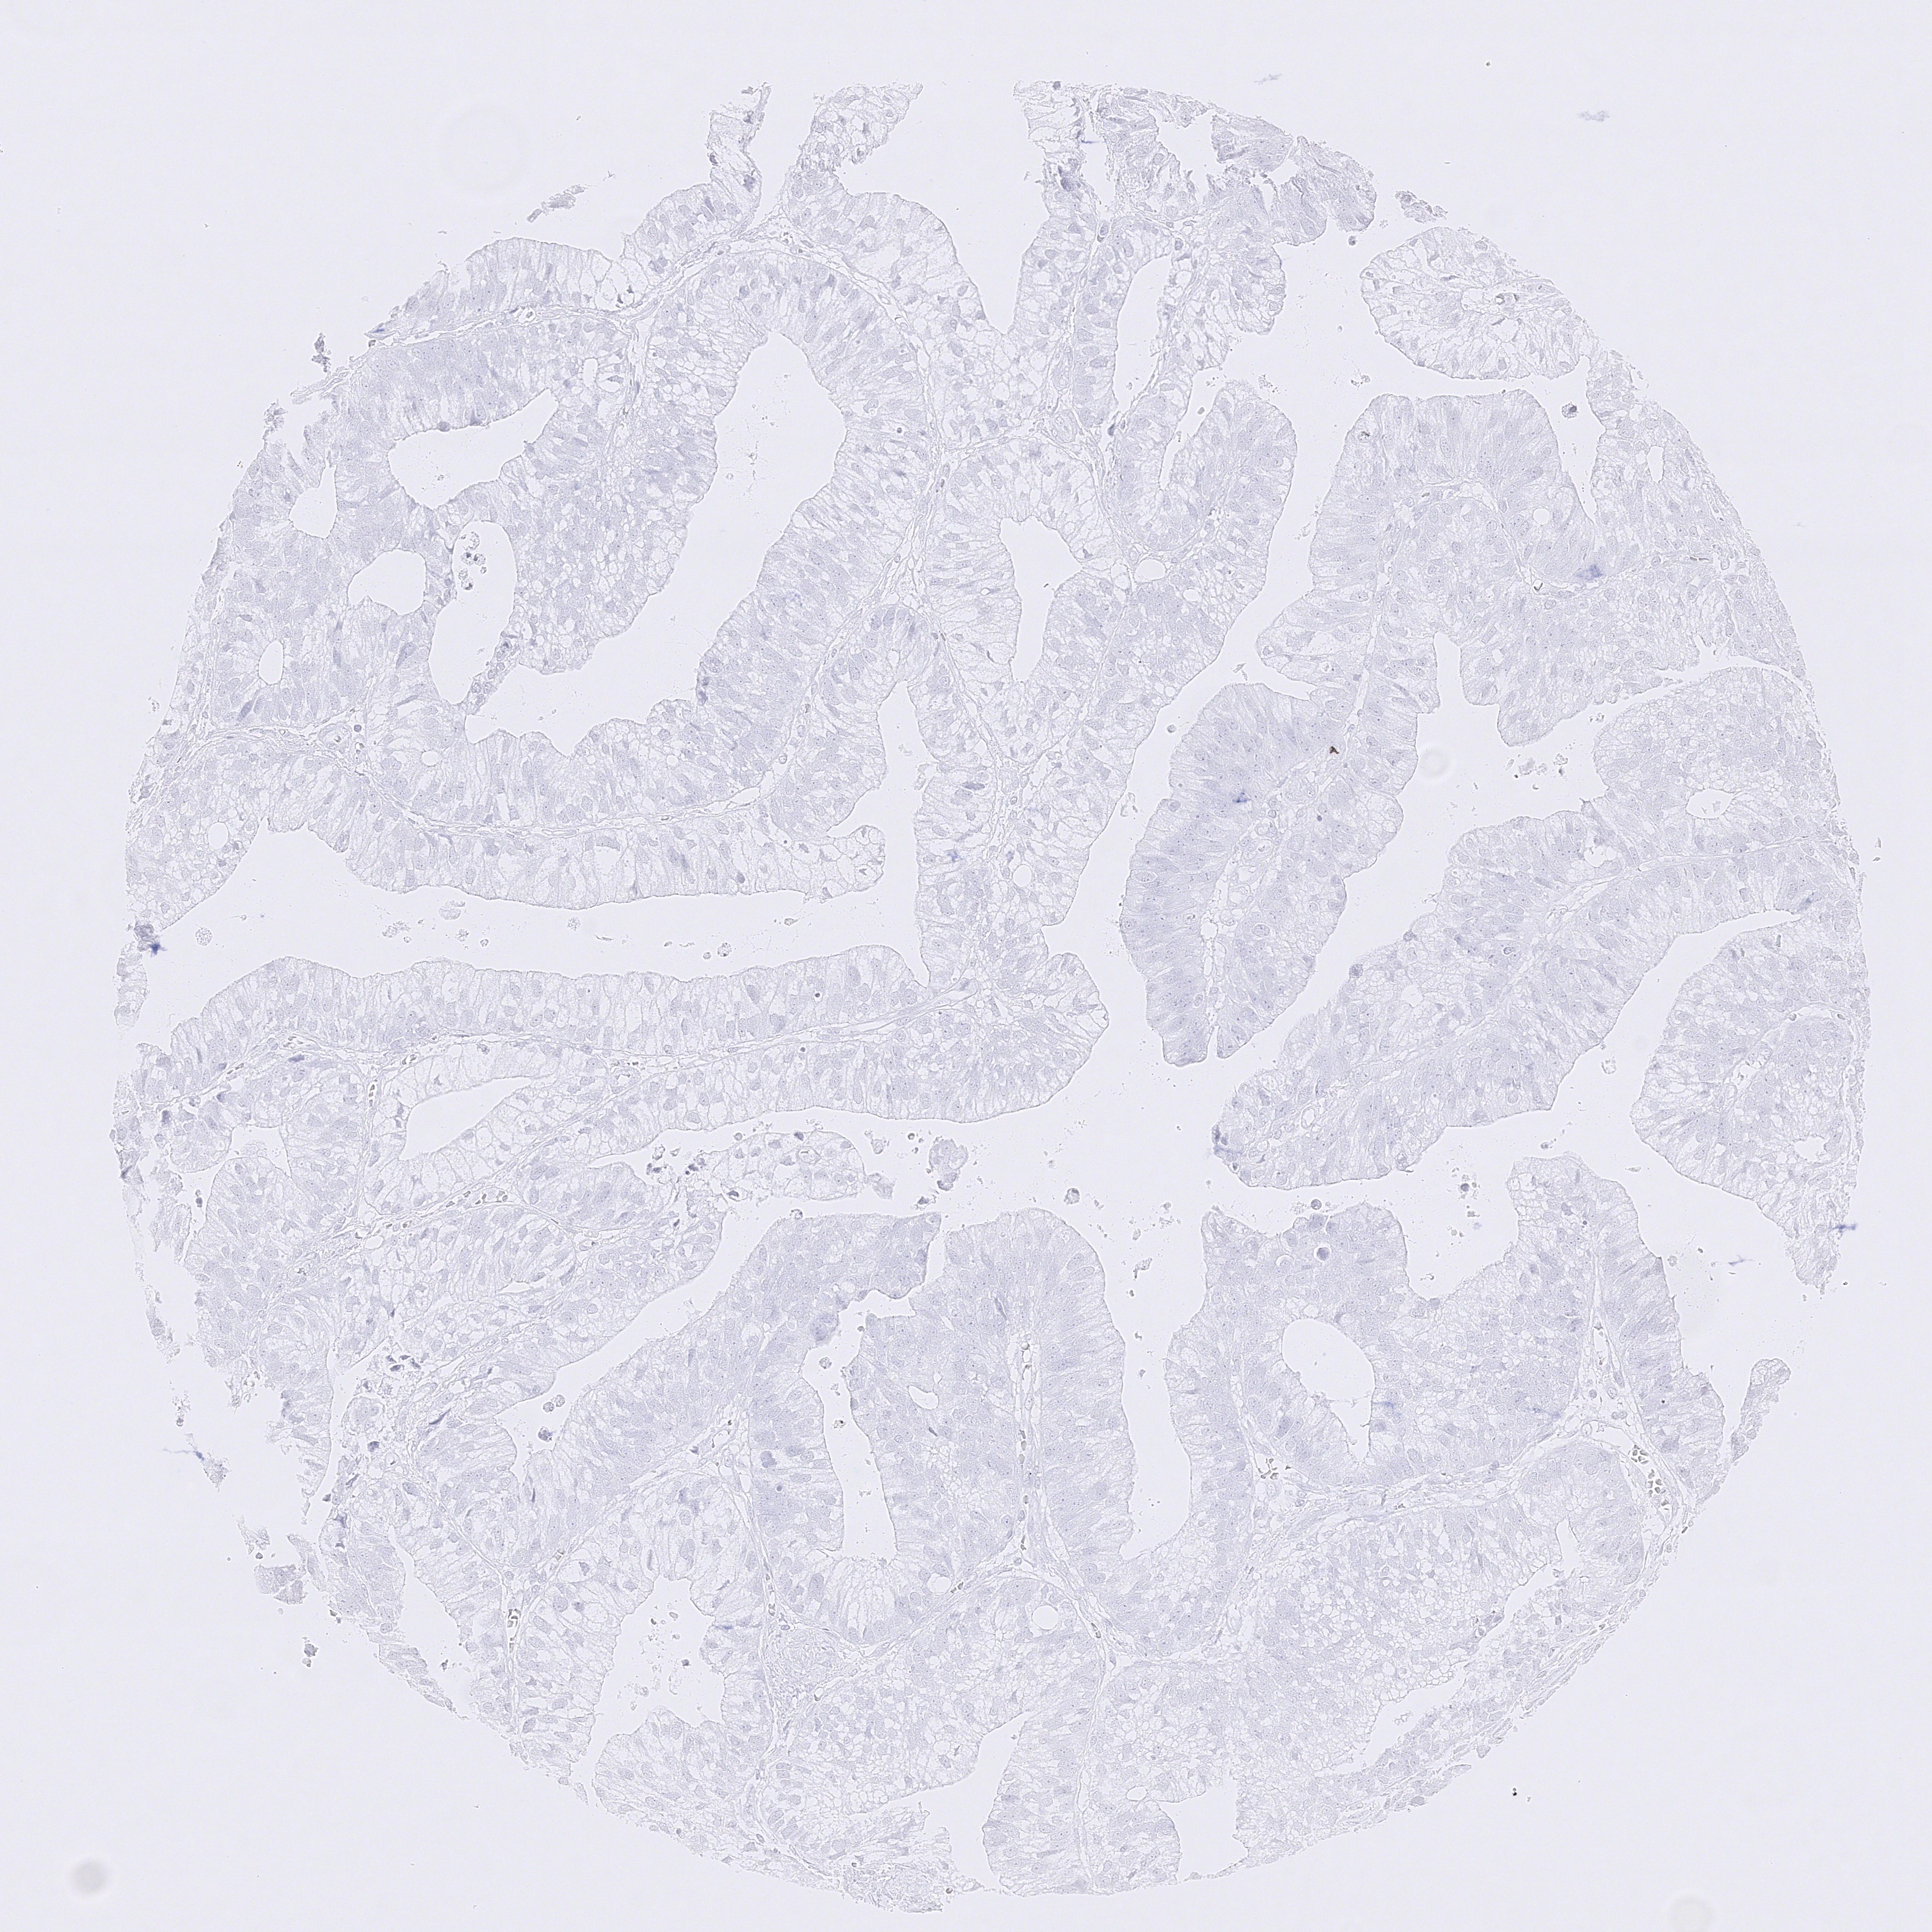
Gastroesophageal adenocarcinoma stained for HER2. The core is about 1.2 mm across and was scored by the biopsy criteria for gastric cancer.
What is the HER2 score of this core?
IHC score 0, negative.